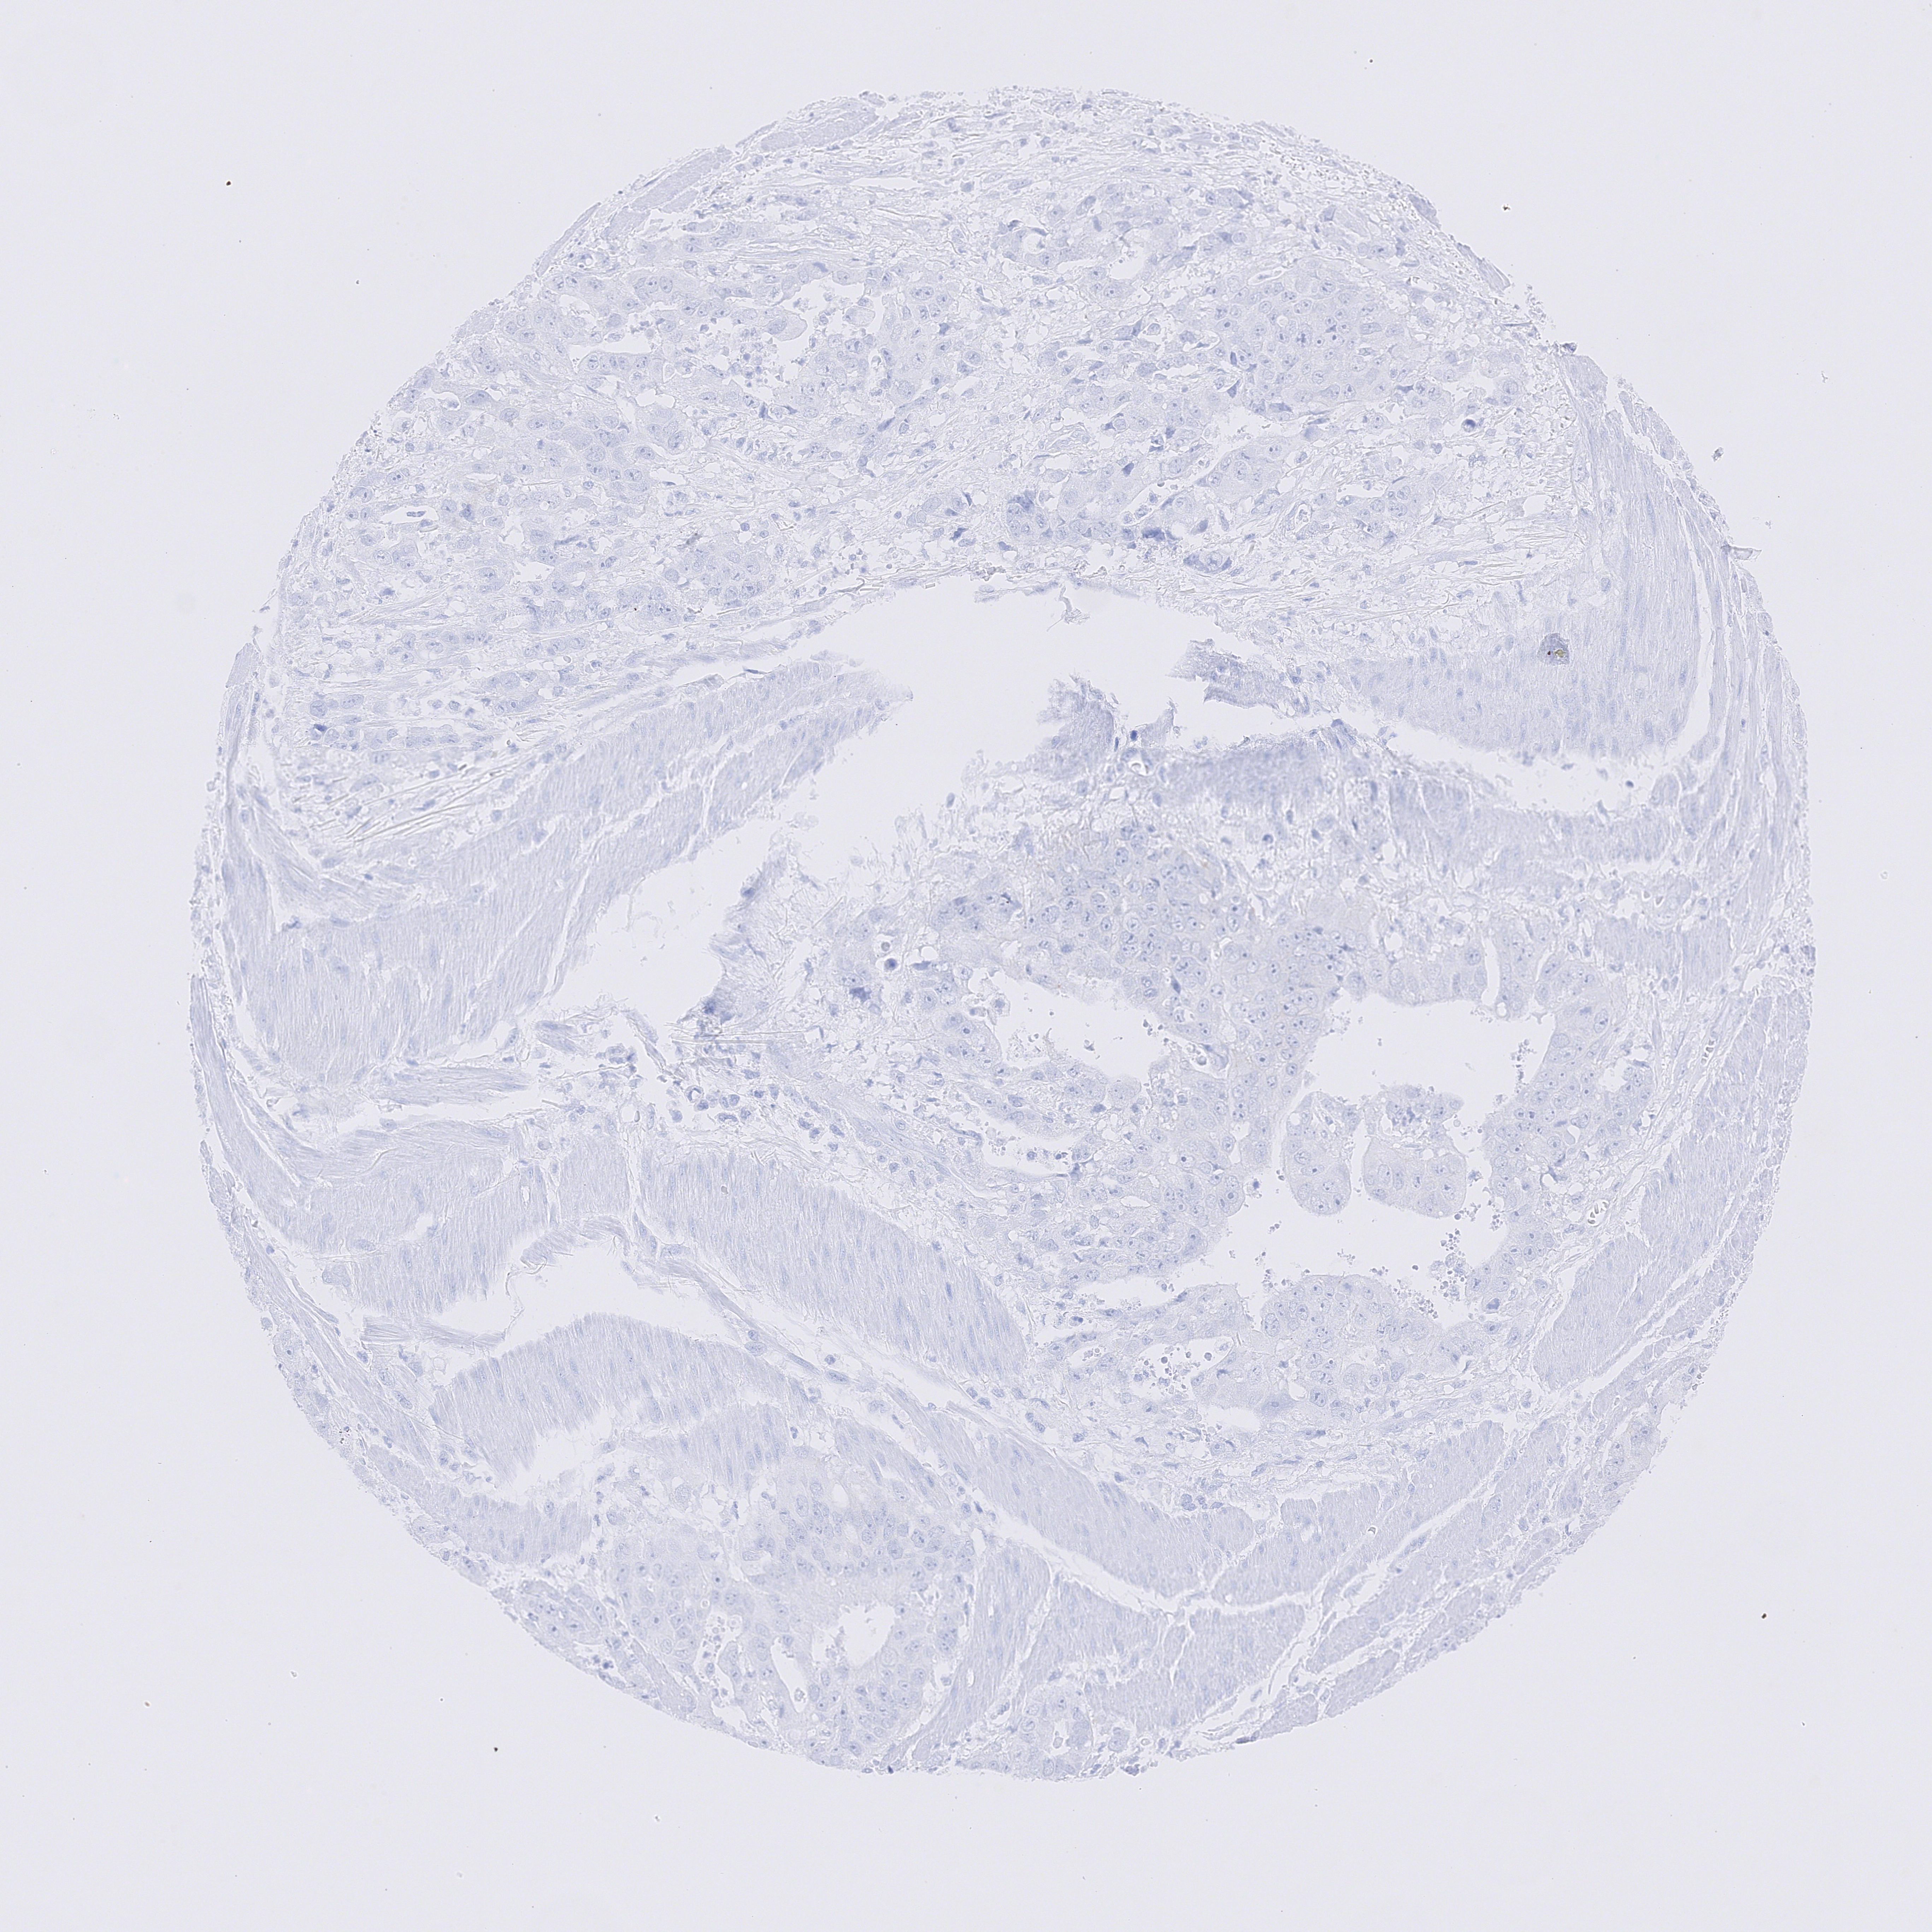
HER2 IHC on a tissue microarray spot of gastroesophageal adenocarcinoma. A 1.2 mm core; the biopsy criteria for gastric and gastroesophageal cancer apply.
HER2 score: 0
Interpretation: negative